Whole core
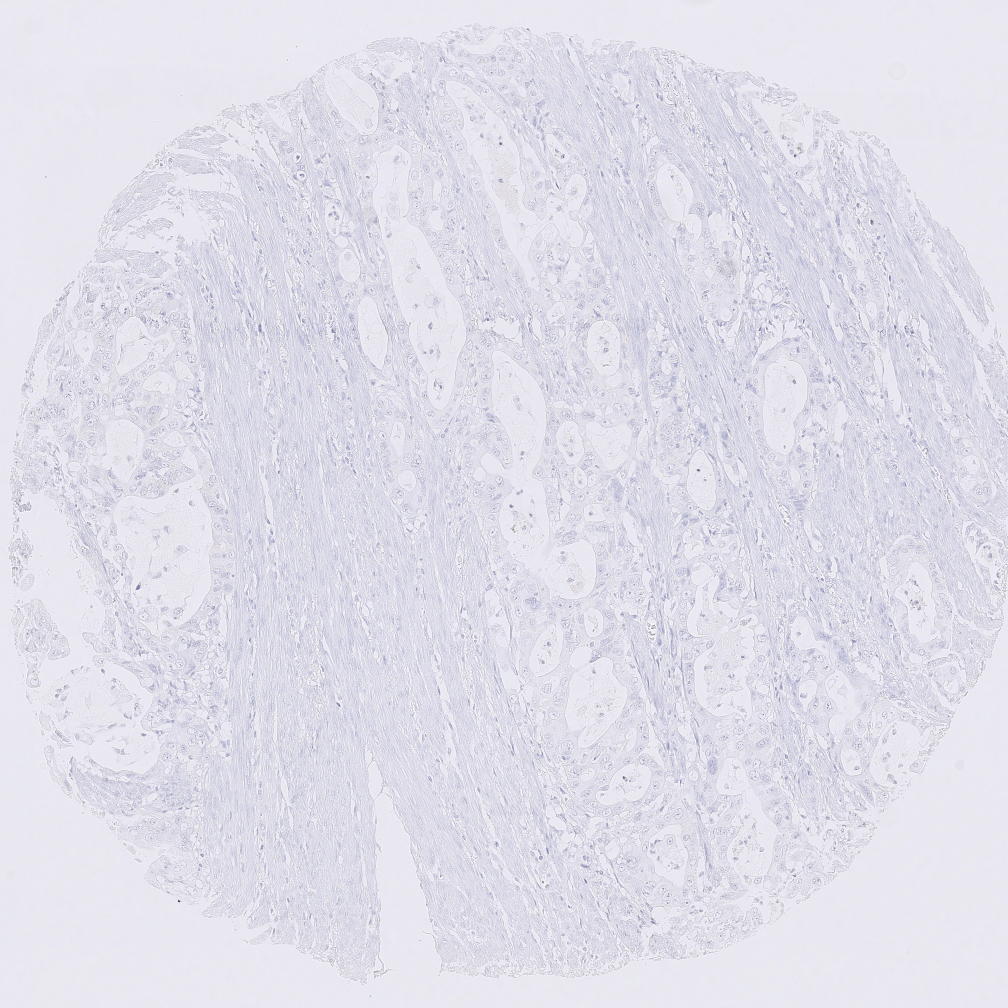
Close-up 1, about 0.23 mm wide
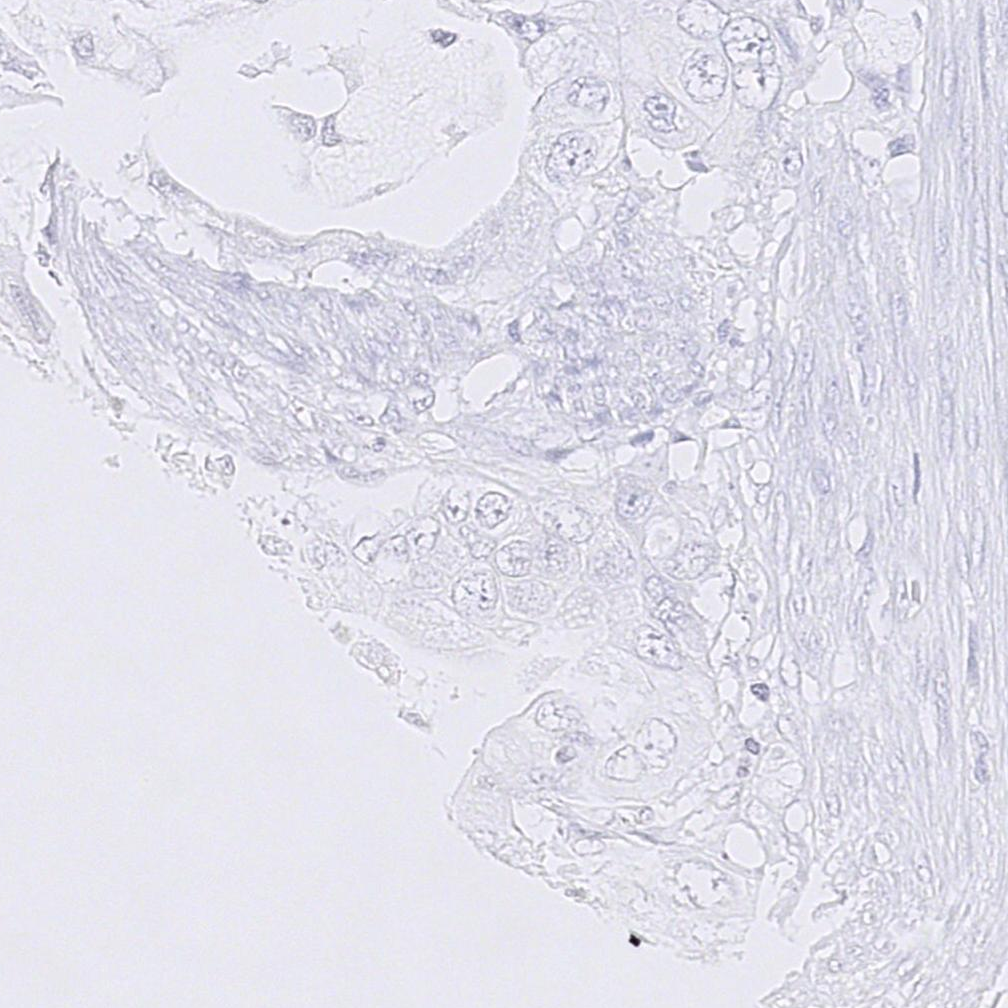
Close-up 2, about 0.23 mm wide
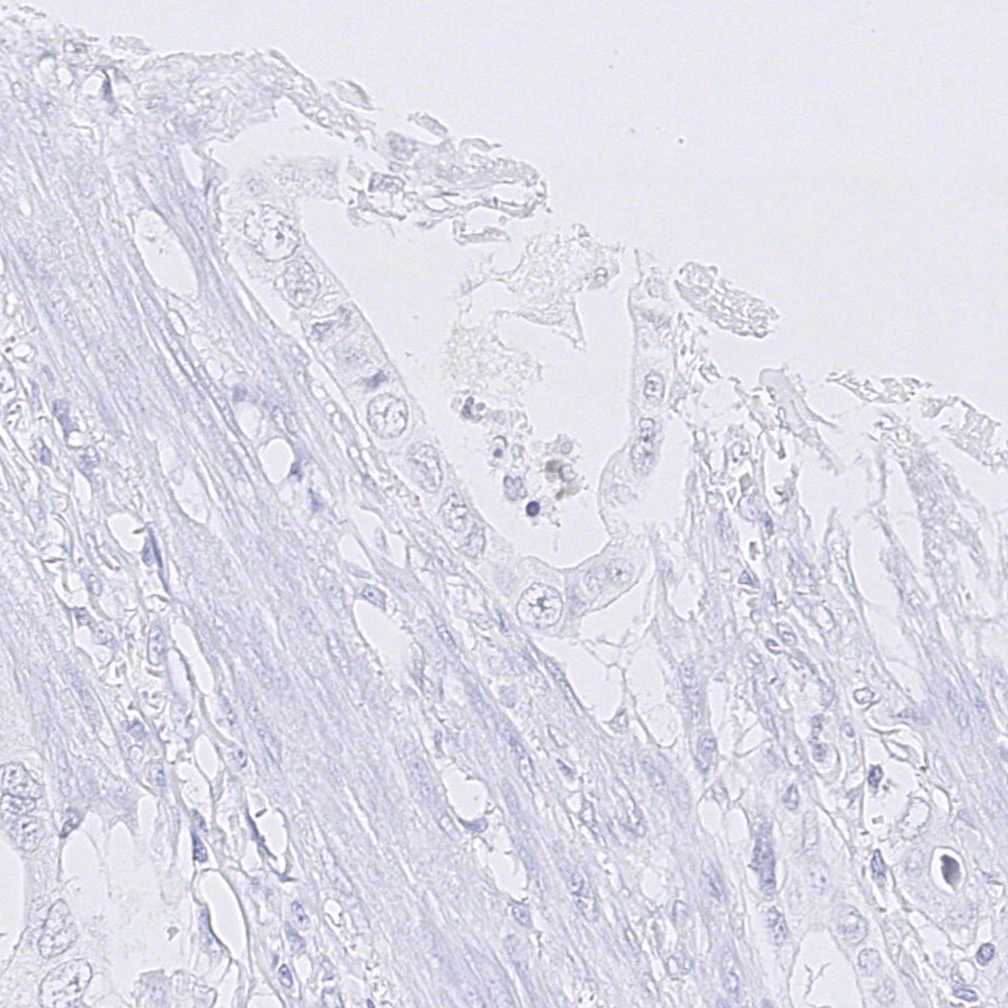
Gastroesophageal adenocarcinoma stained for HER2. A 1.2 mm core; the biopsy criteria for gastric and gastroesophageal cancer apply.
HER2 score: 0
Interpretation: negative